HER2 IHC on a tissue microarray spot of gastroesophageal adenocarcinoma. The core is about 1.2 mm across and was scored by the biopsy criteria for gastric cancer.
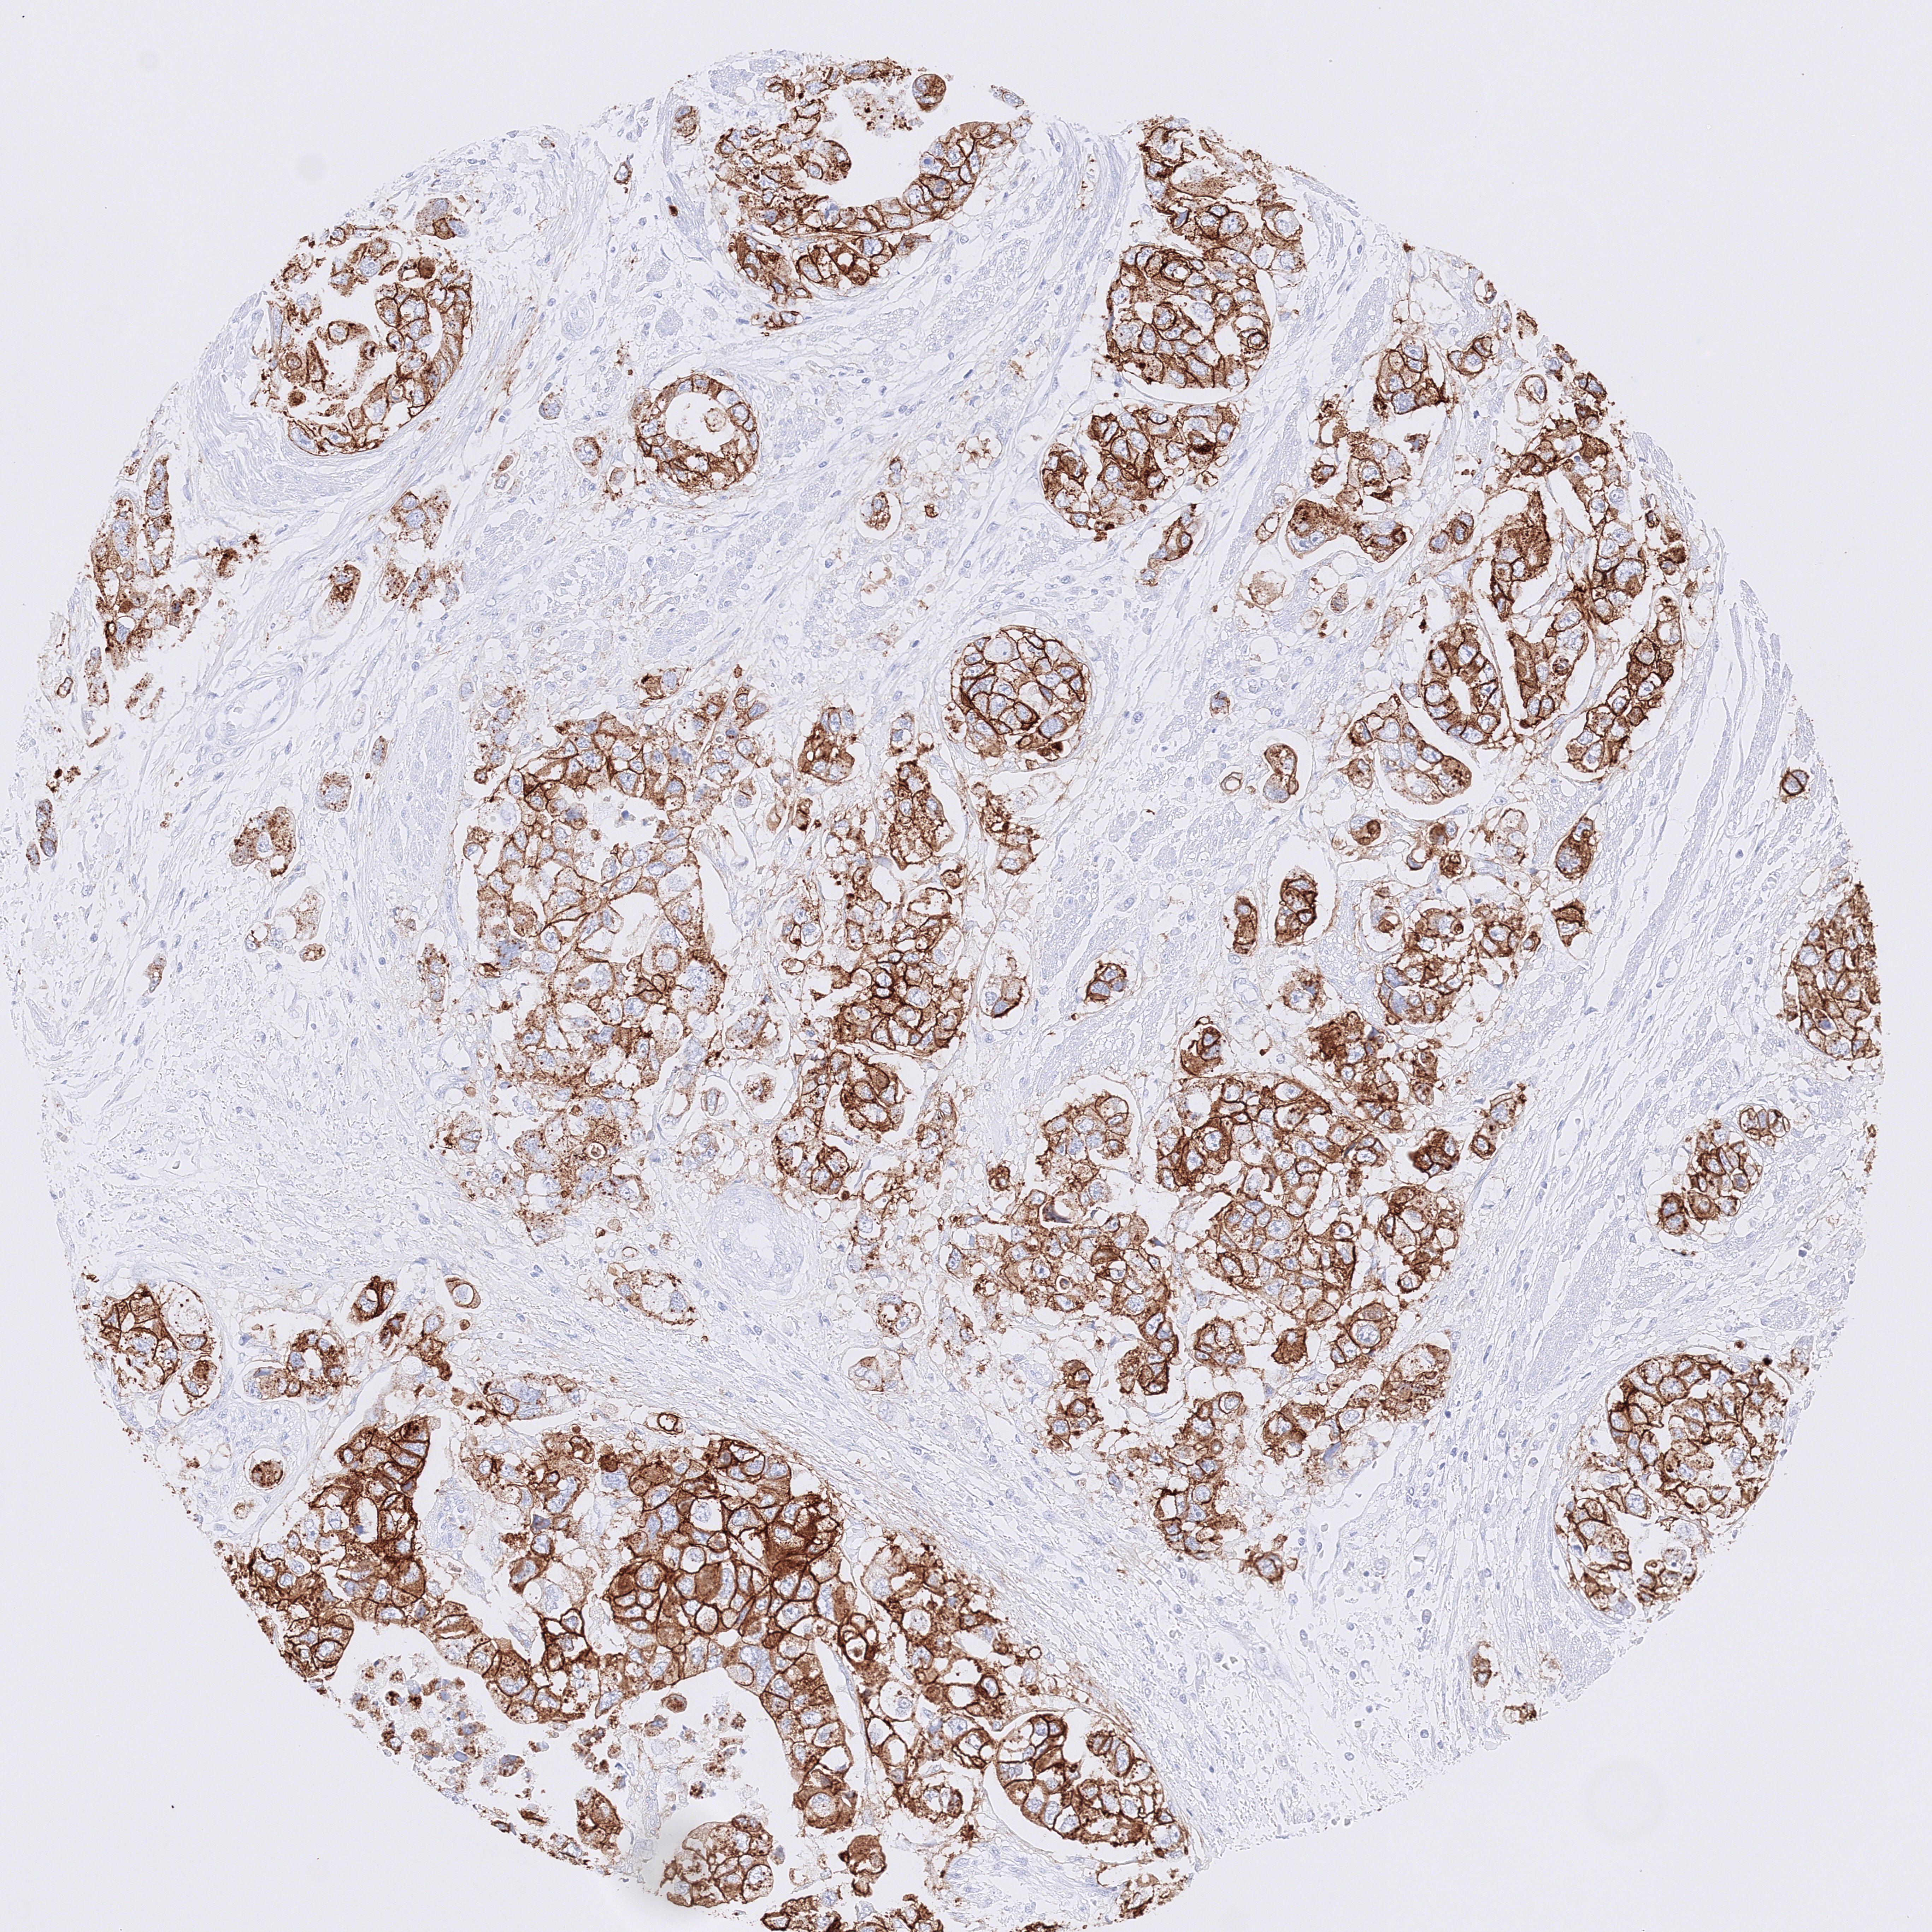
HER2 IHC score: 3+
Interpretation: positive